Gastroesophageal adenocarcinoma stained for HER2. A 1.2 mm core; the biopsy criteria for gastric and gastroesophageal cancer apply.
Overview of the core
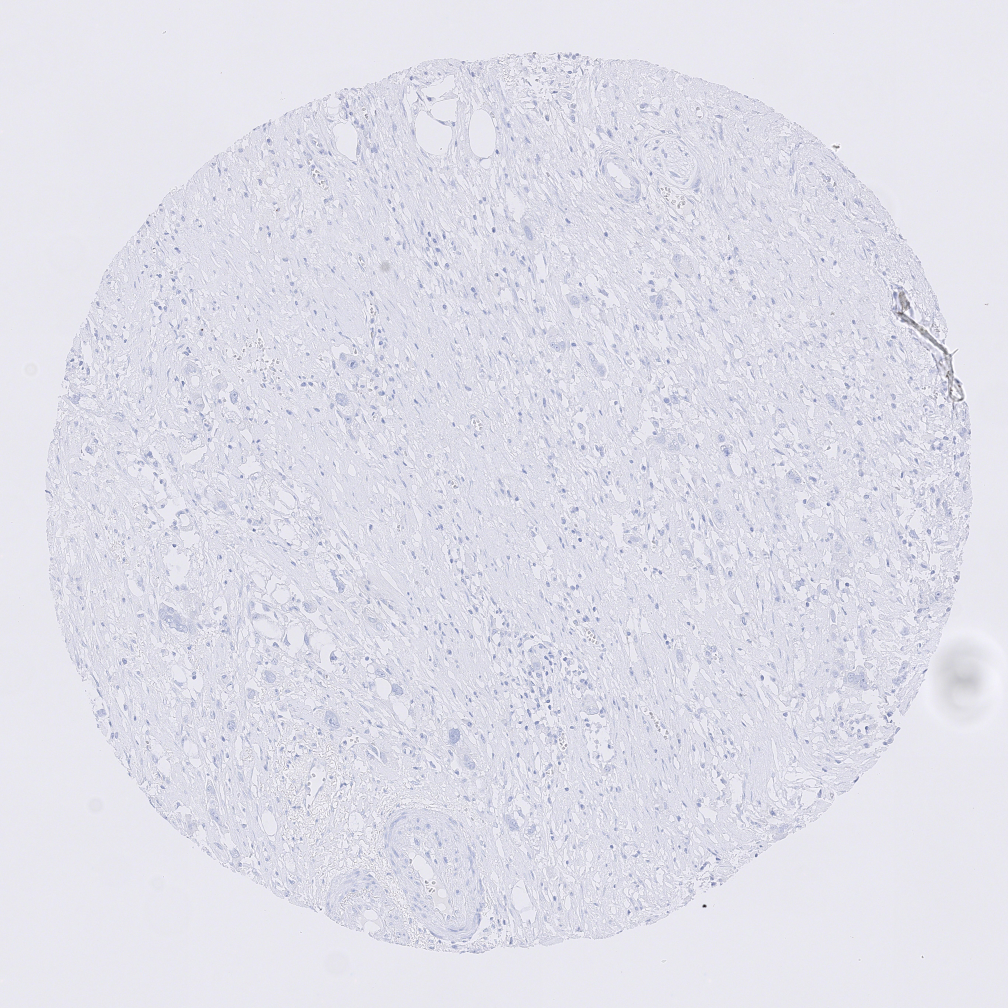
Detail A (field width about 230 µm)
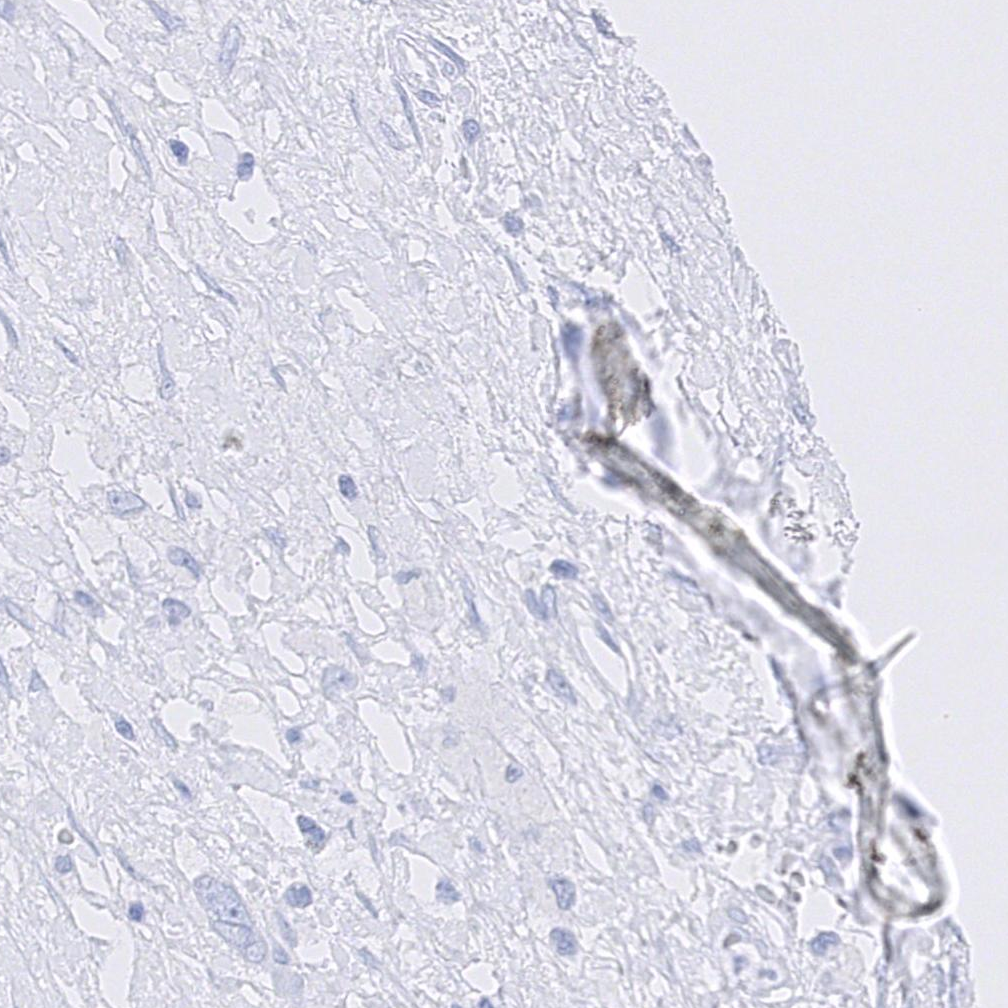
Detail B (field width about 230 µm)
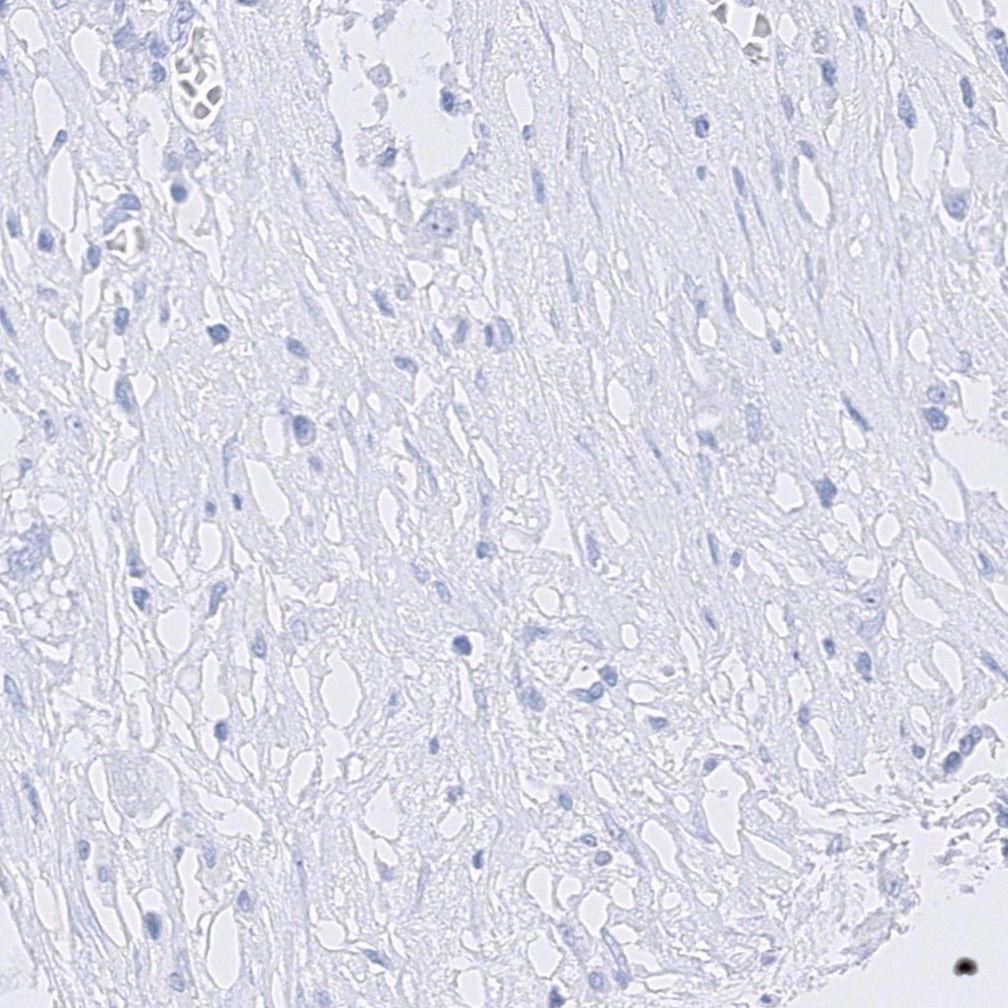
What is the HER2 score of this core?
HER2 IHC score 0, defined as no membrane staining, or staining in fewer than 5 tumor cells. The result is negative.